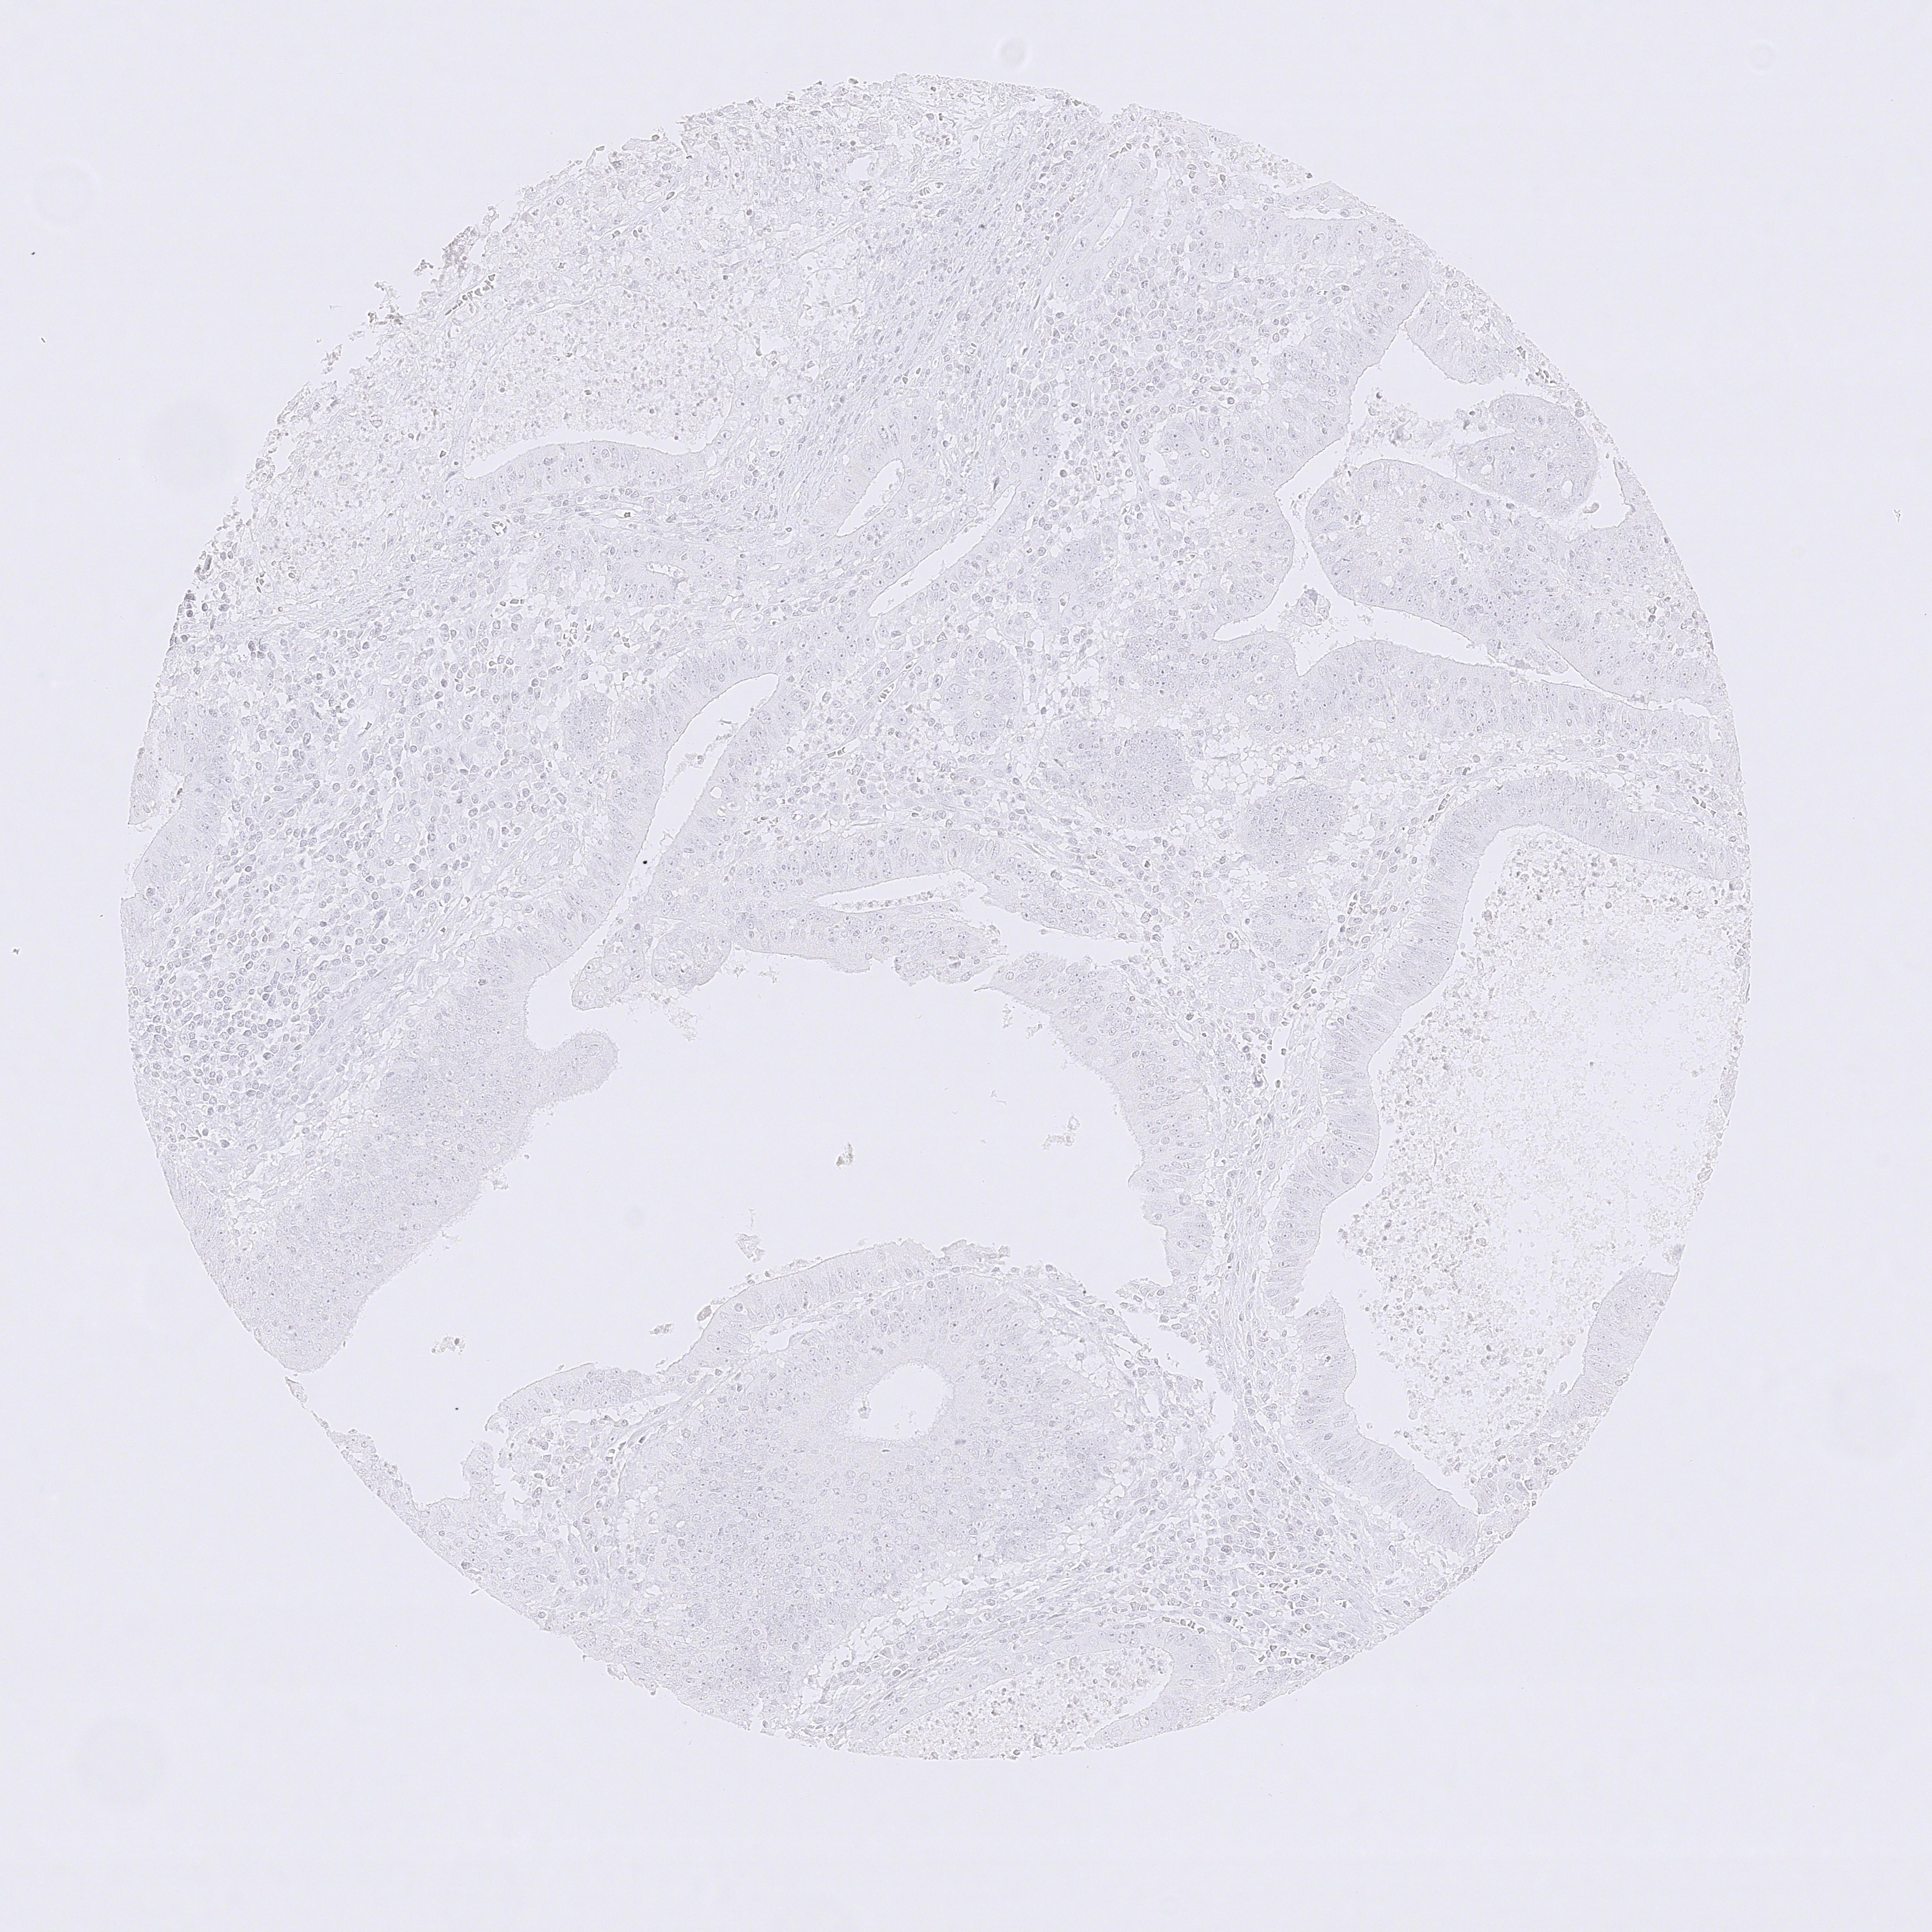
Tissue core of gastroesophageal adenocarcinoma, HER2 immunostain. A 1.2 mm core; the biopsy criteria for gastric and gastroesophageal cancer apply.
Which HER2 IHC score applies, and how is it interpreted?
IHC score 0, negative.